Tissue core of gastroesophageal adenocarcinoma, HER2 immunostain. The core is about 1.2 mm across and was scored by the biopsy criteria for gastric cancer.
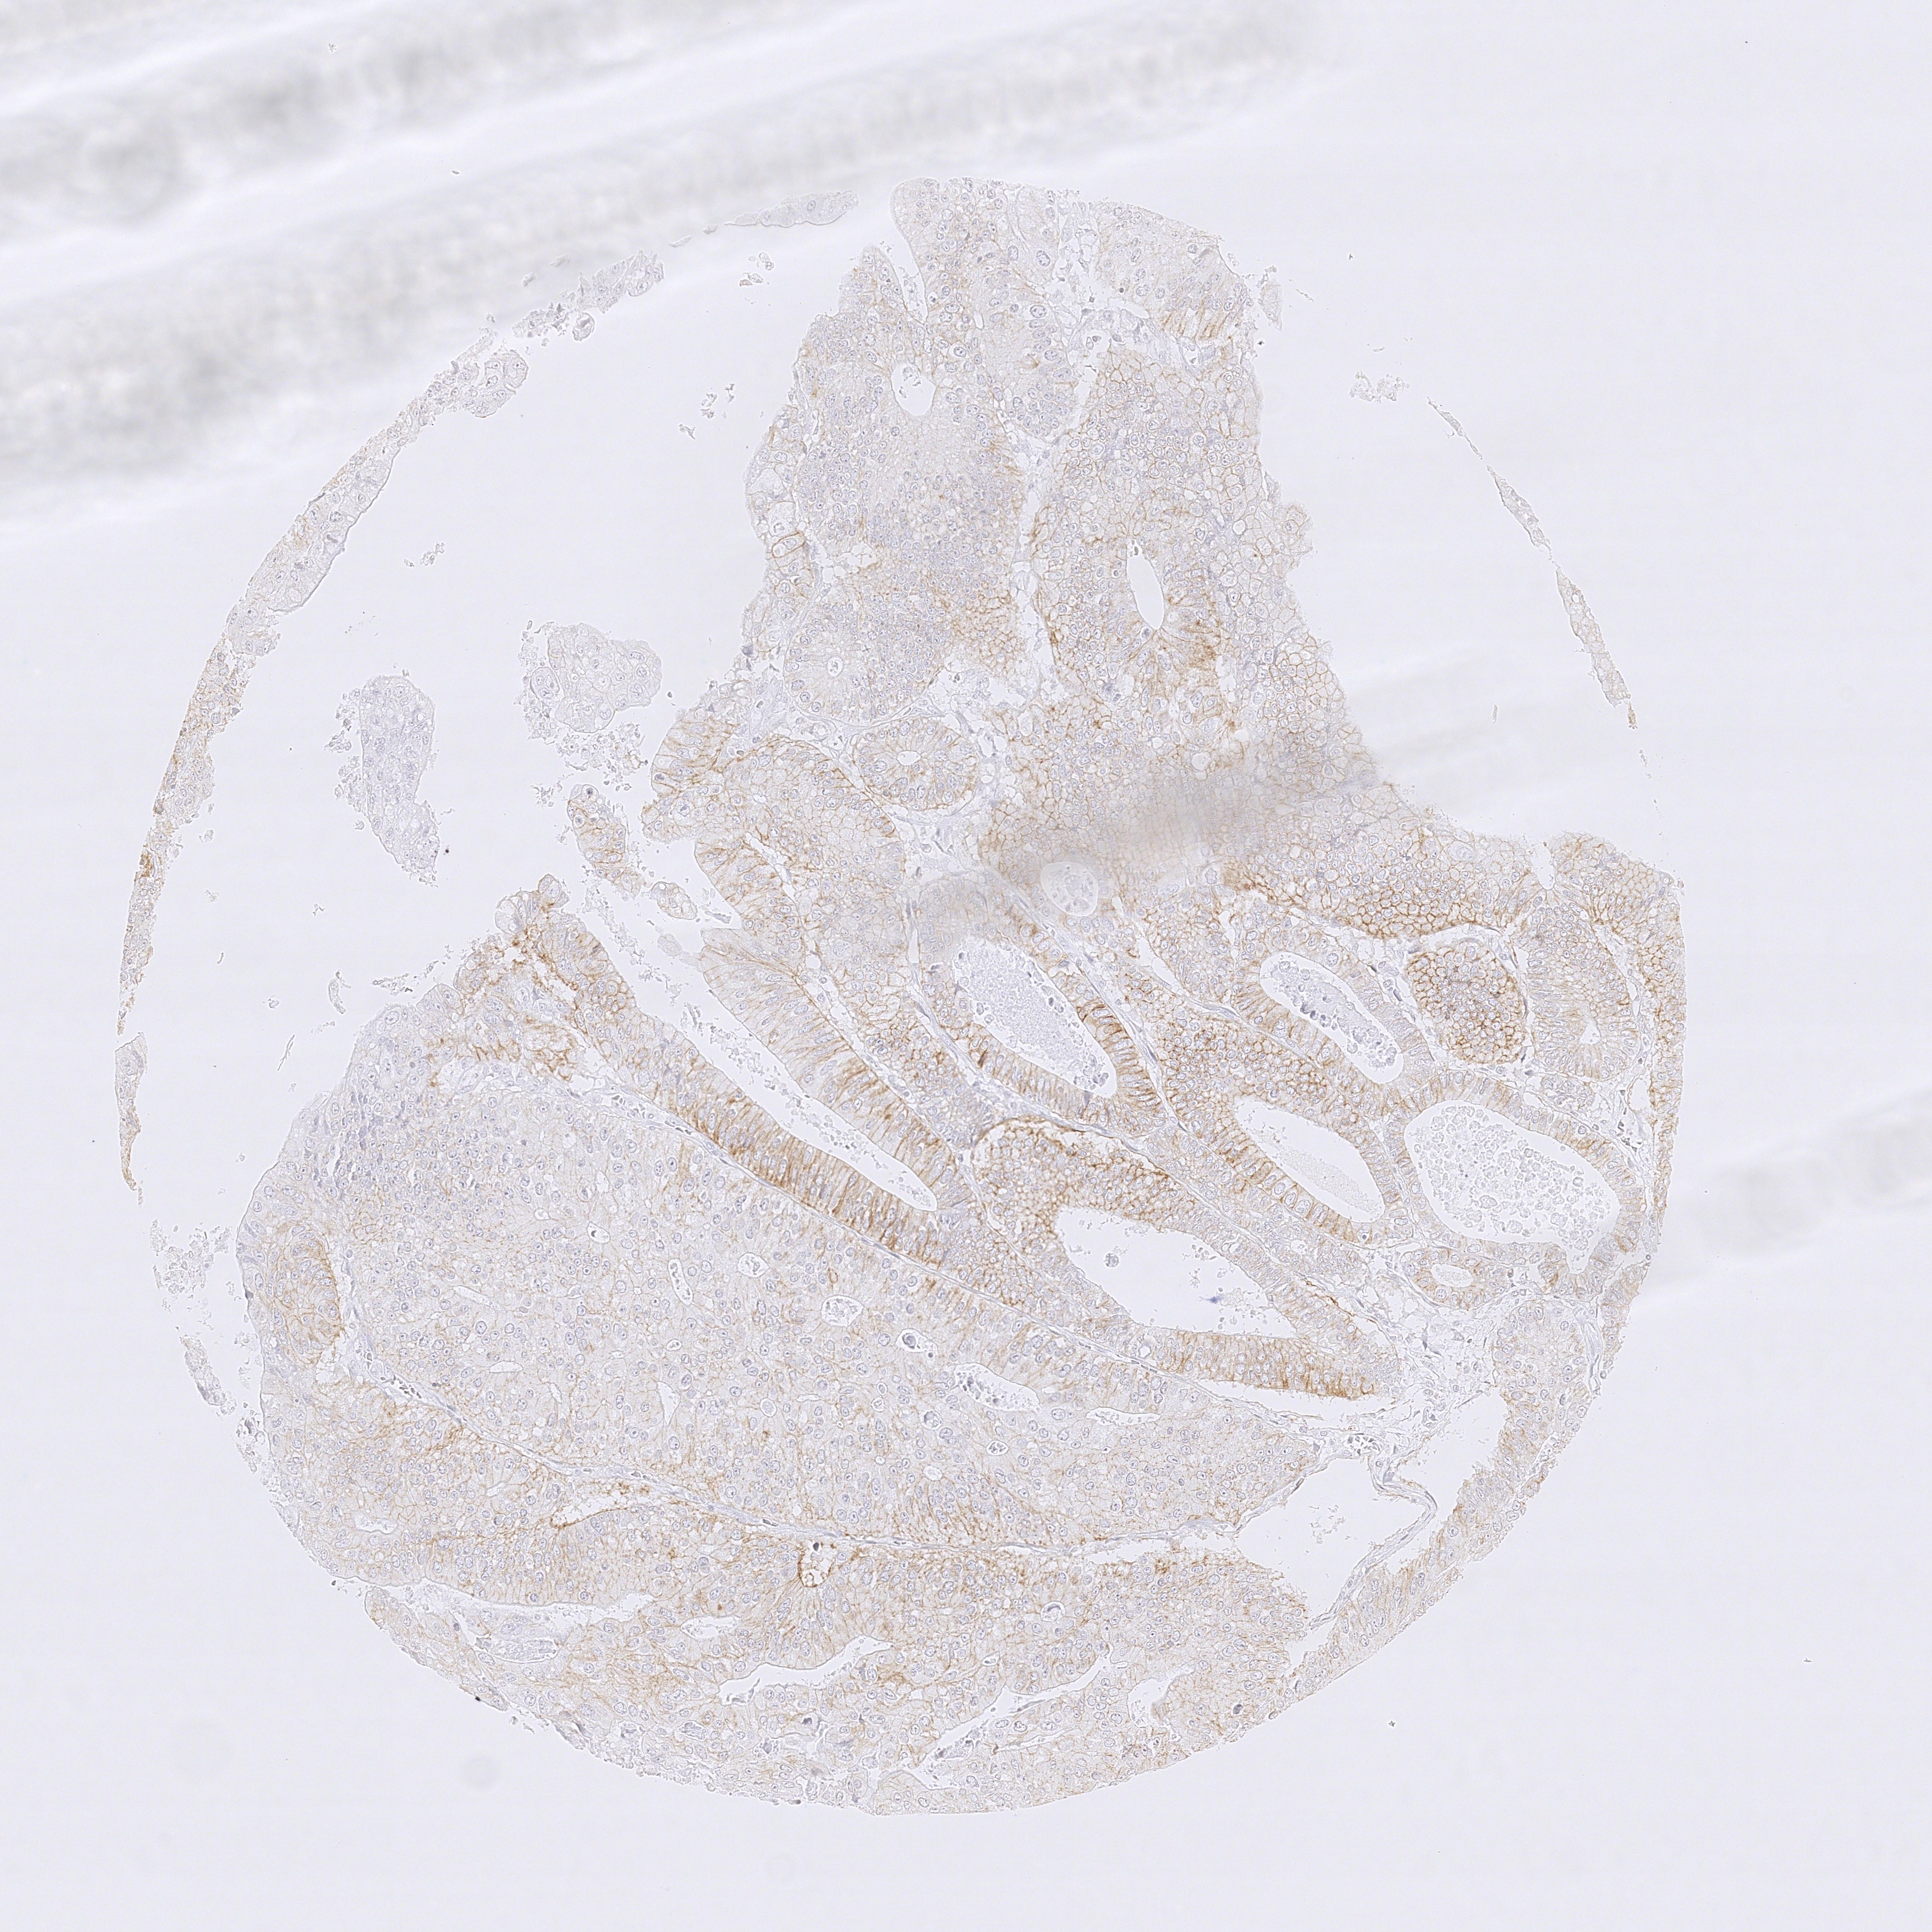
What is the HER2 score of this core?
IHC score: 2+ (equivocal).
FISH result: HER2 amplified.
Final HER2 status: positive.